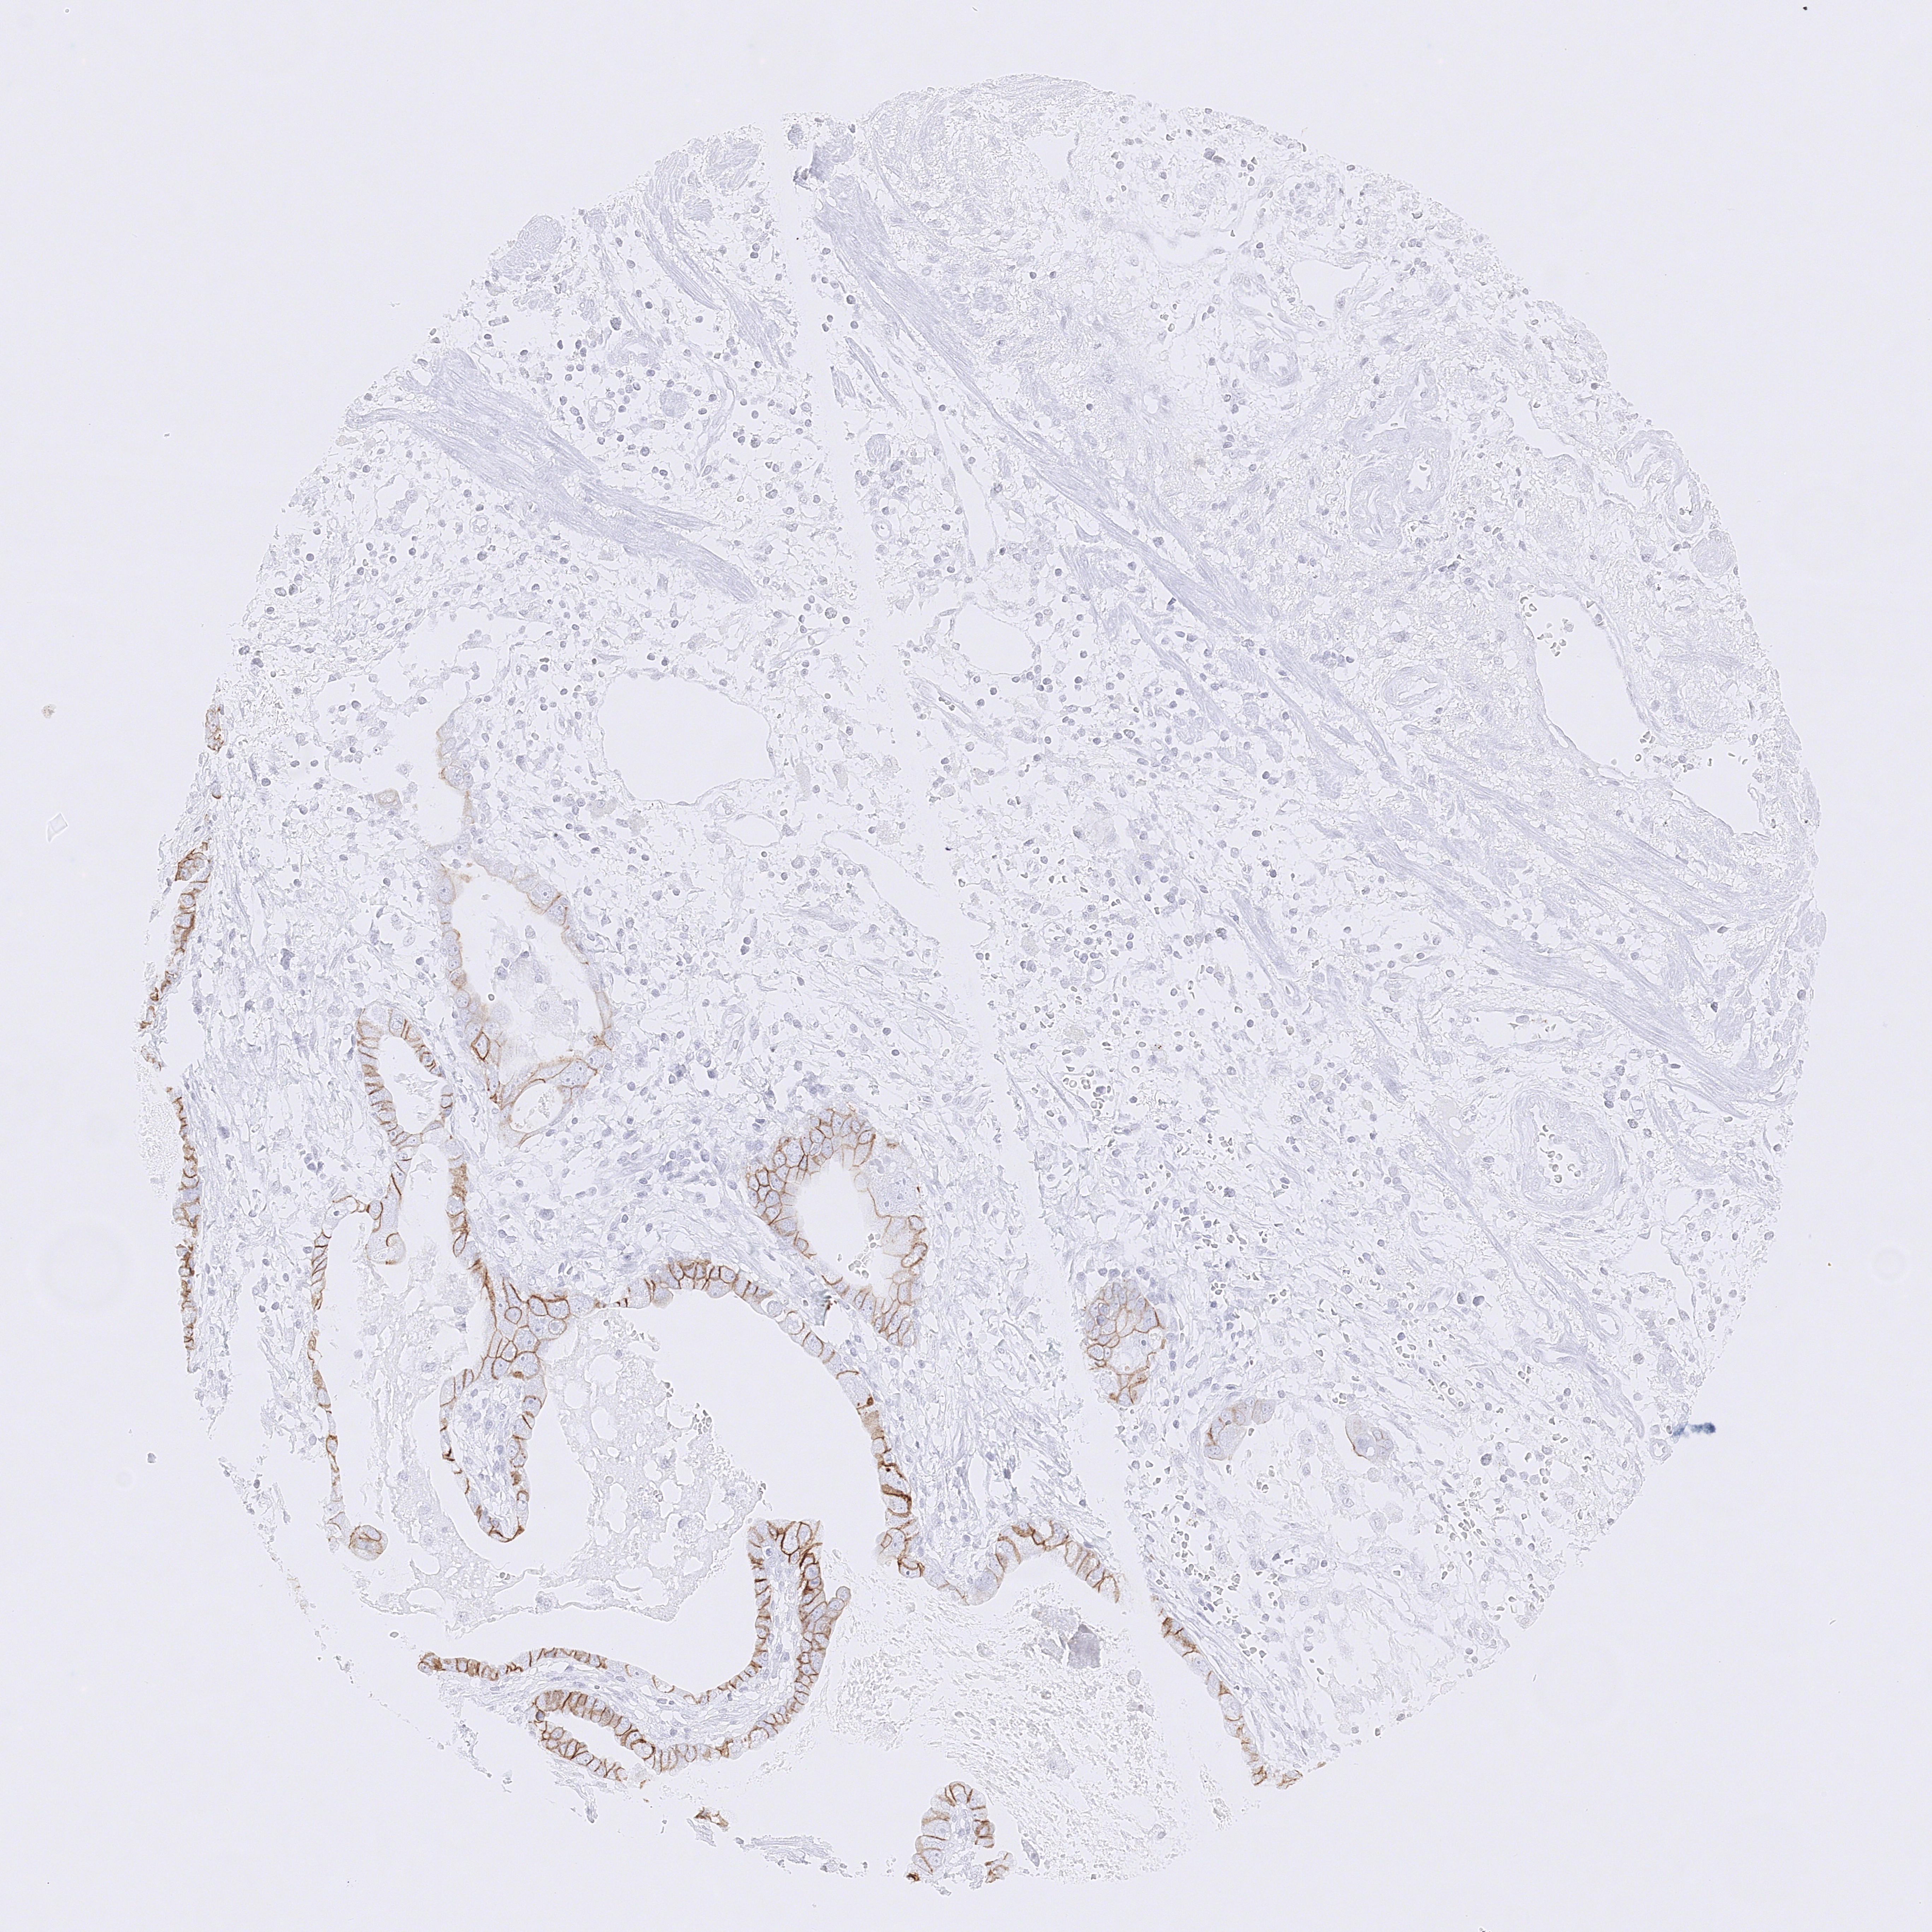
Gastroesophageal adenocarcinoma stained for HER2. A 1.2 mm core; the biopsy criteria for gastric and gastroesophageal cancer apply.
IHC score: 2+
Interpretation: equivocal. In situ hybridization is needed.
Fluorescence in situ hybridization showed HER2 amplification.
The final HER2 status is positive.